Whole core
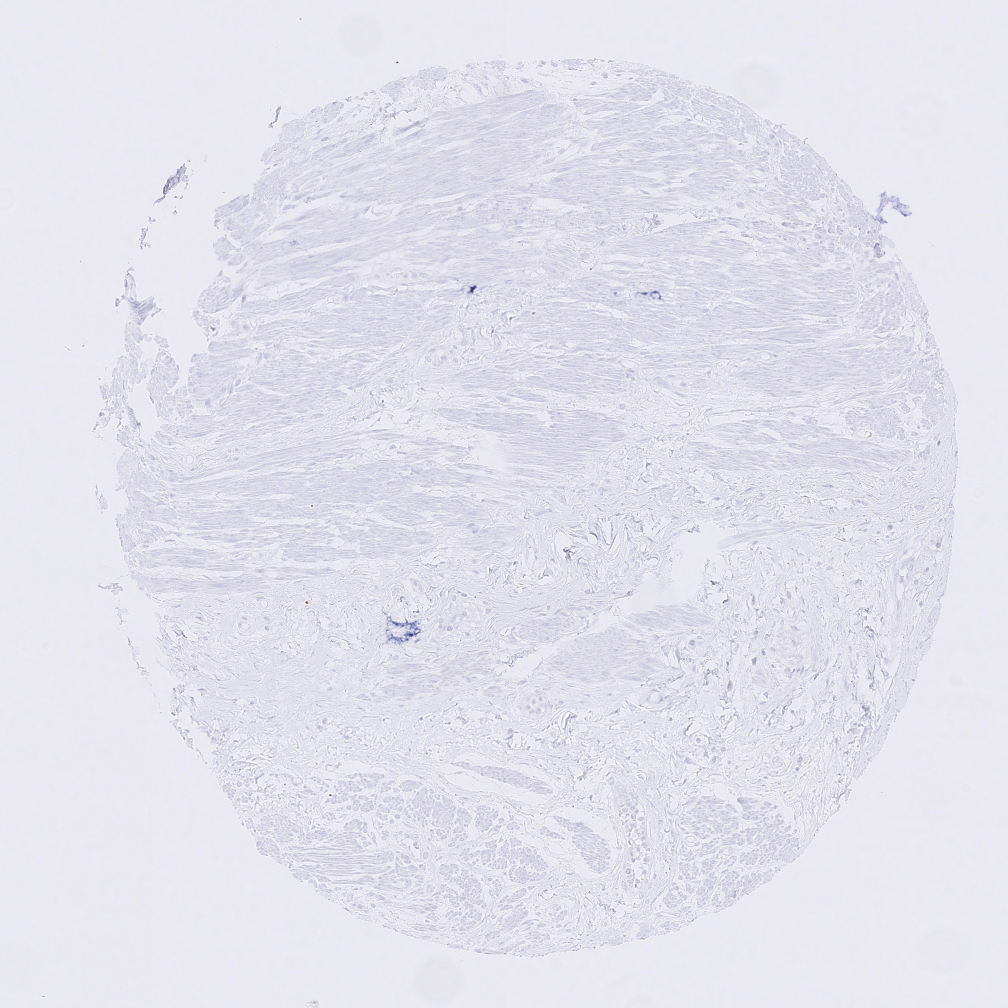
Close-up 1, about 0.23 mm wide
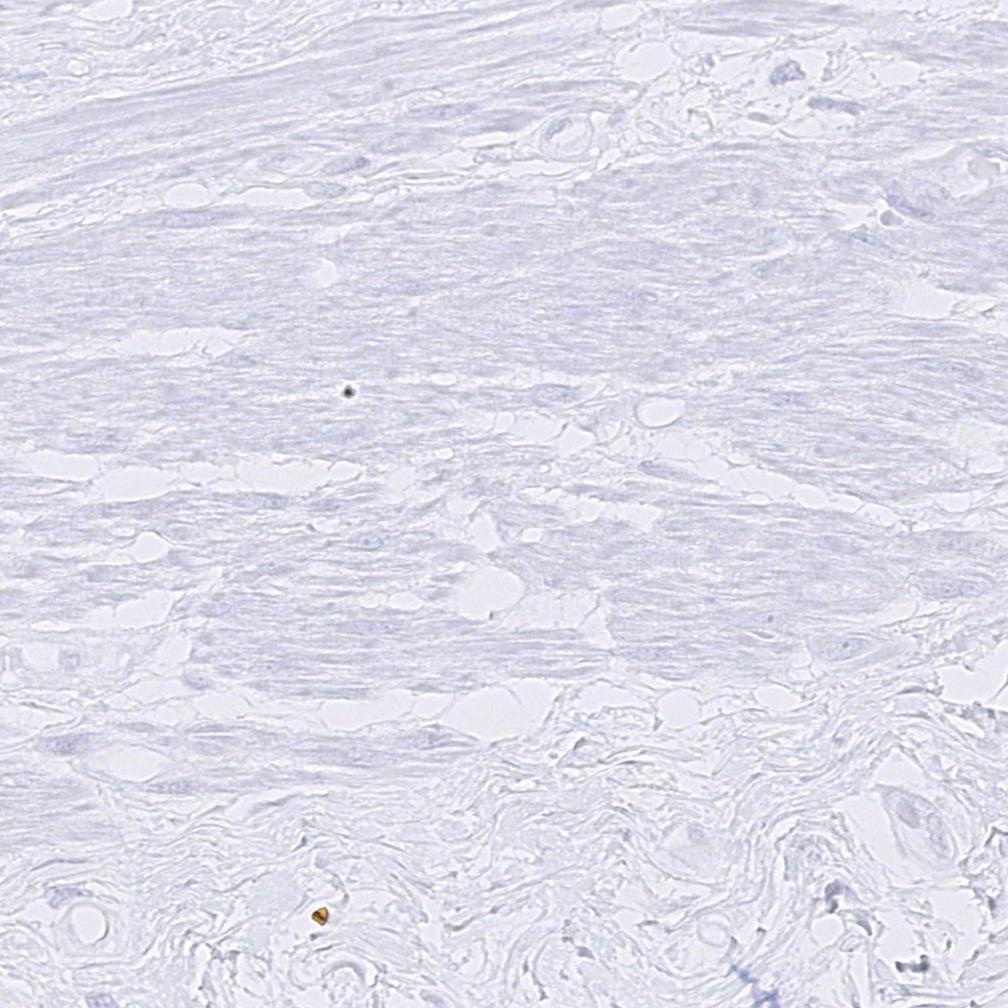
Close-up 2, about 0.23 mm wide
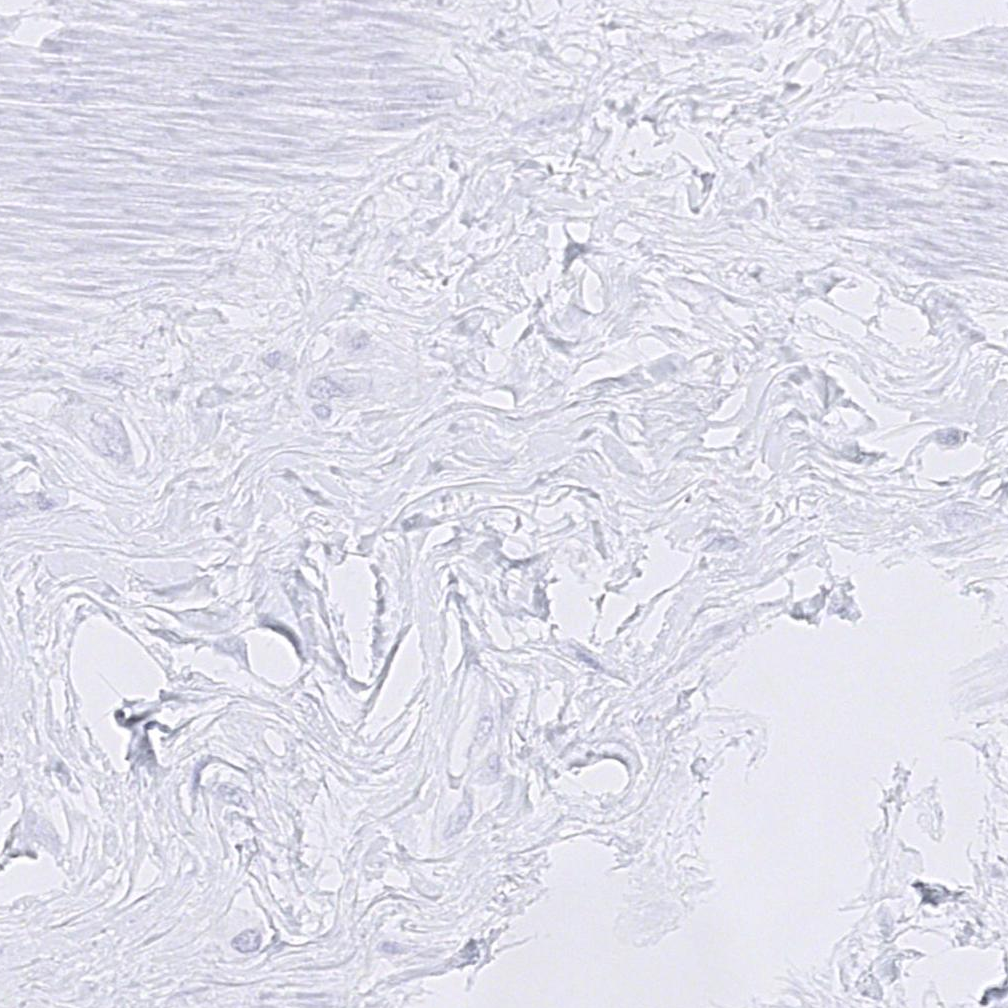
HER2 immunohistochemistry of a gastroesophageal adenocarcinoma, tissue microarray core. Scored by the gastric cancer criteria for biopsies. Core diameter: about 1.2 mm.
Negative for HER2 by immunohistochemistry (score 0).